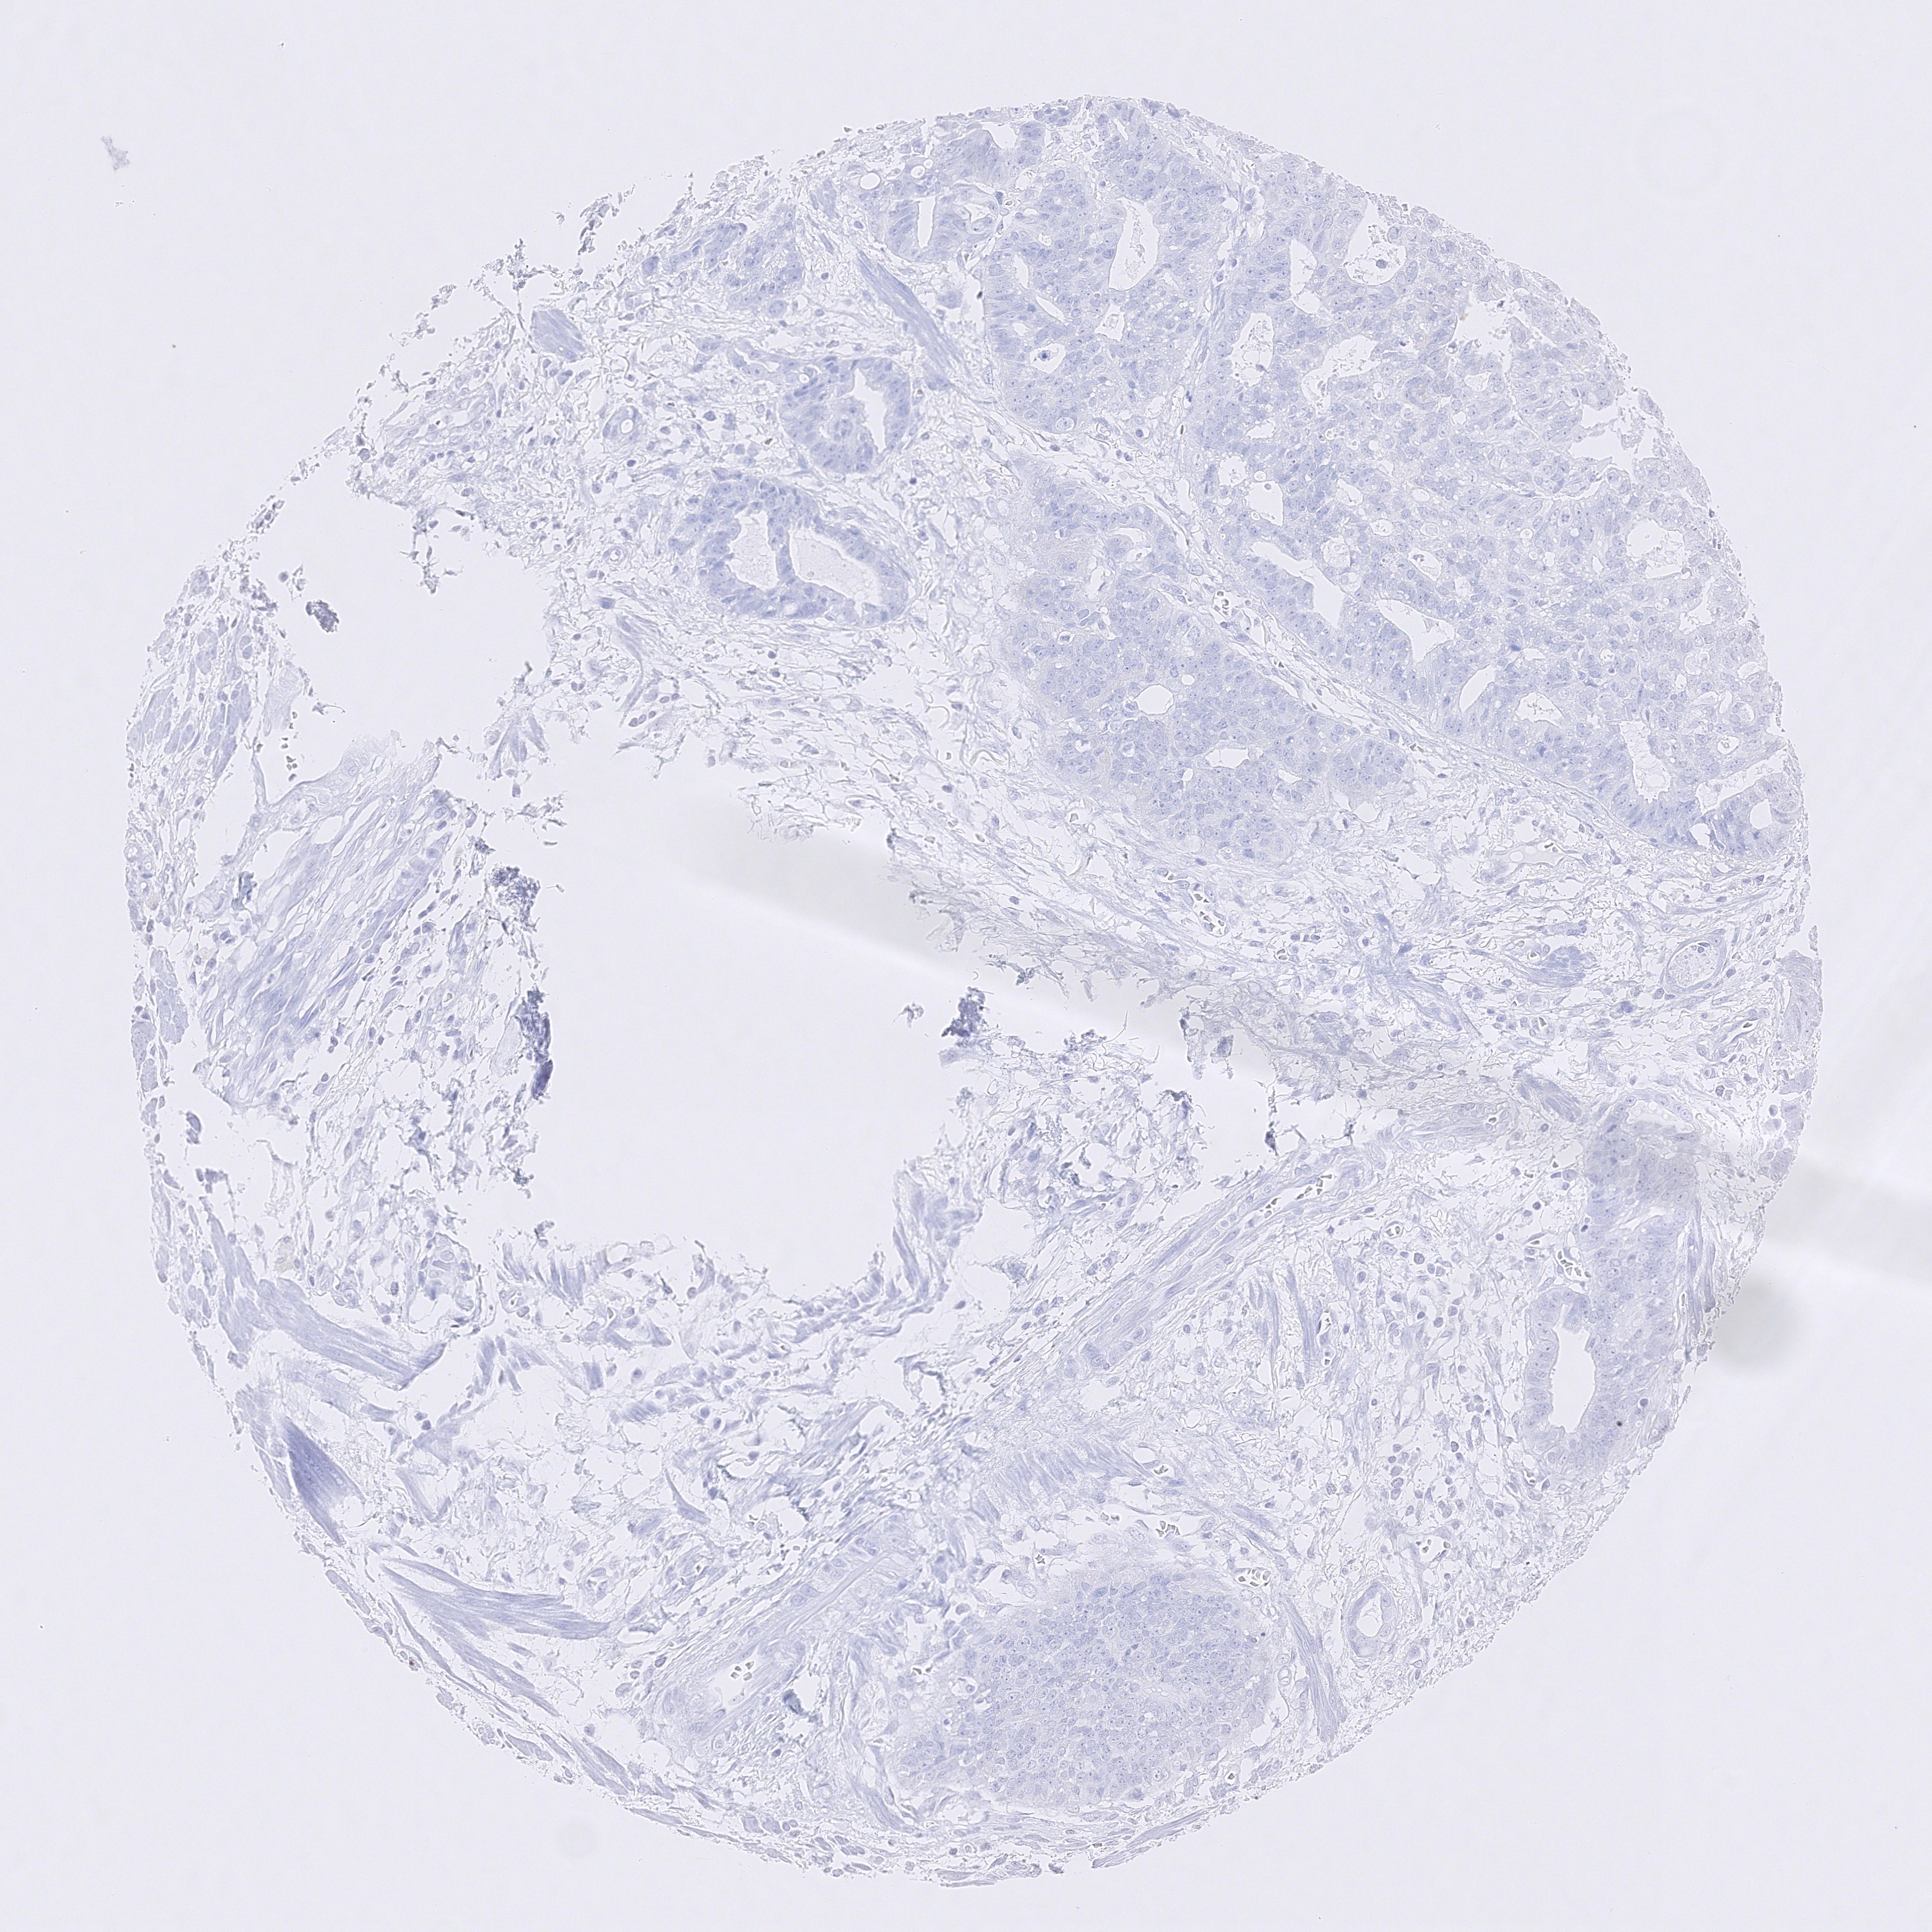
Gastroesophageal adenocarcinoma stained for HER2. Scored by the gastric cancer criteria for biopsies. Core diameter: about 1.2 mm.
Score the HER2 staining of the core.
IHC score: 0 (negative).